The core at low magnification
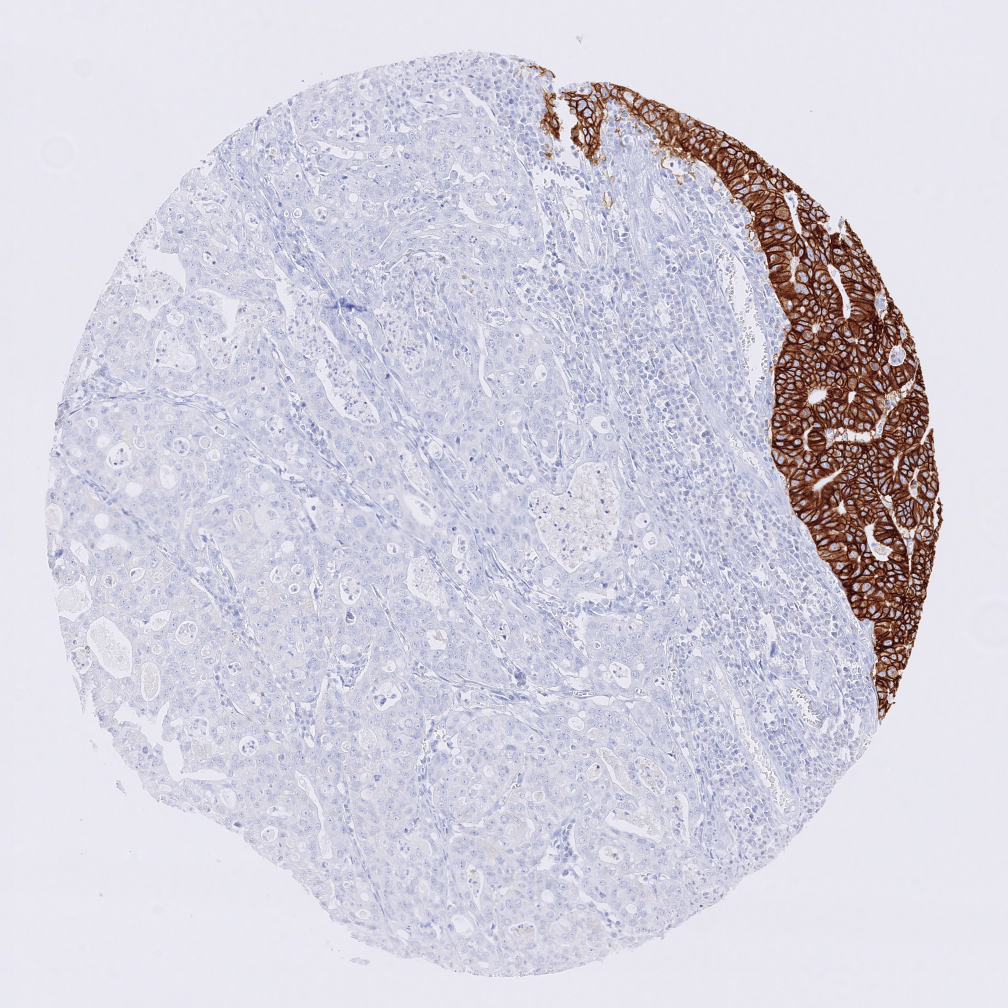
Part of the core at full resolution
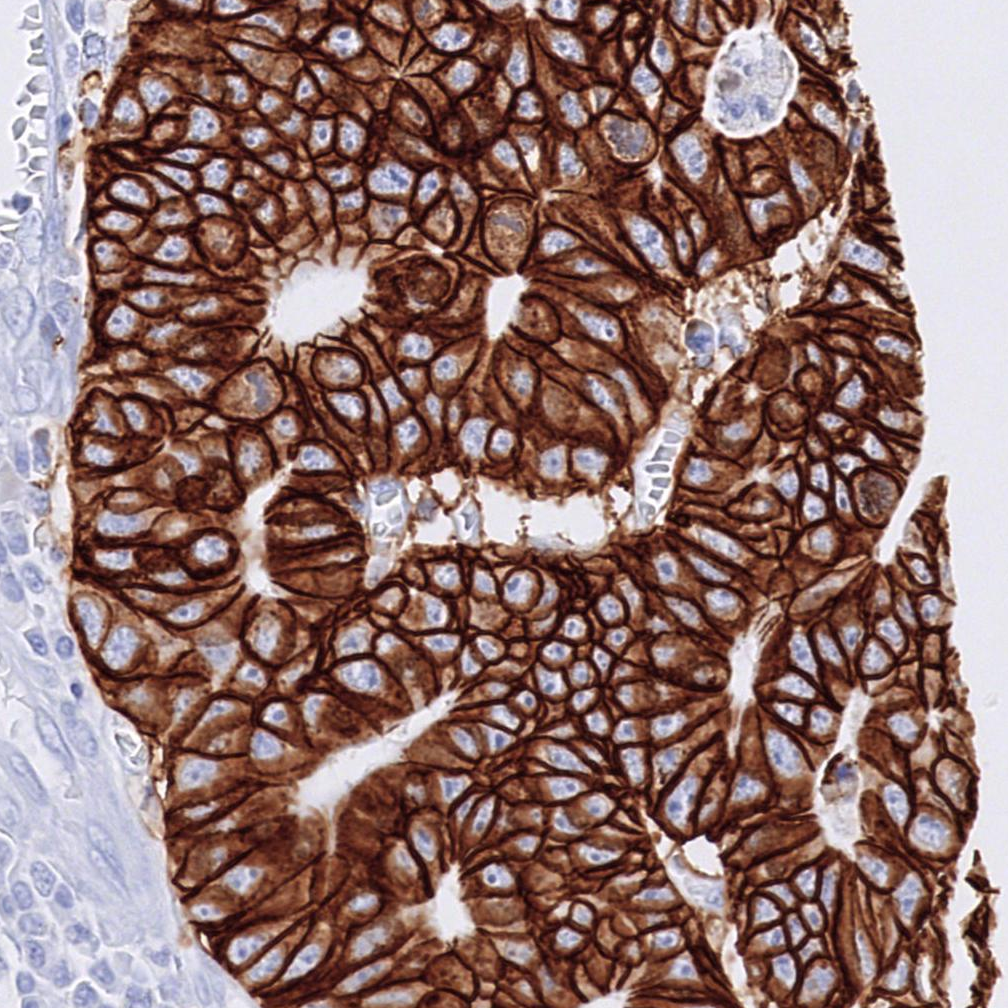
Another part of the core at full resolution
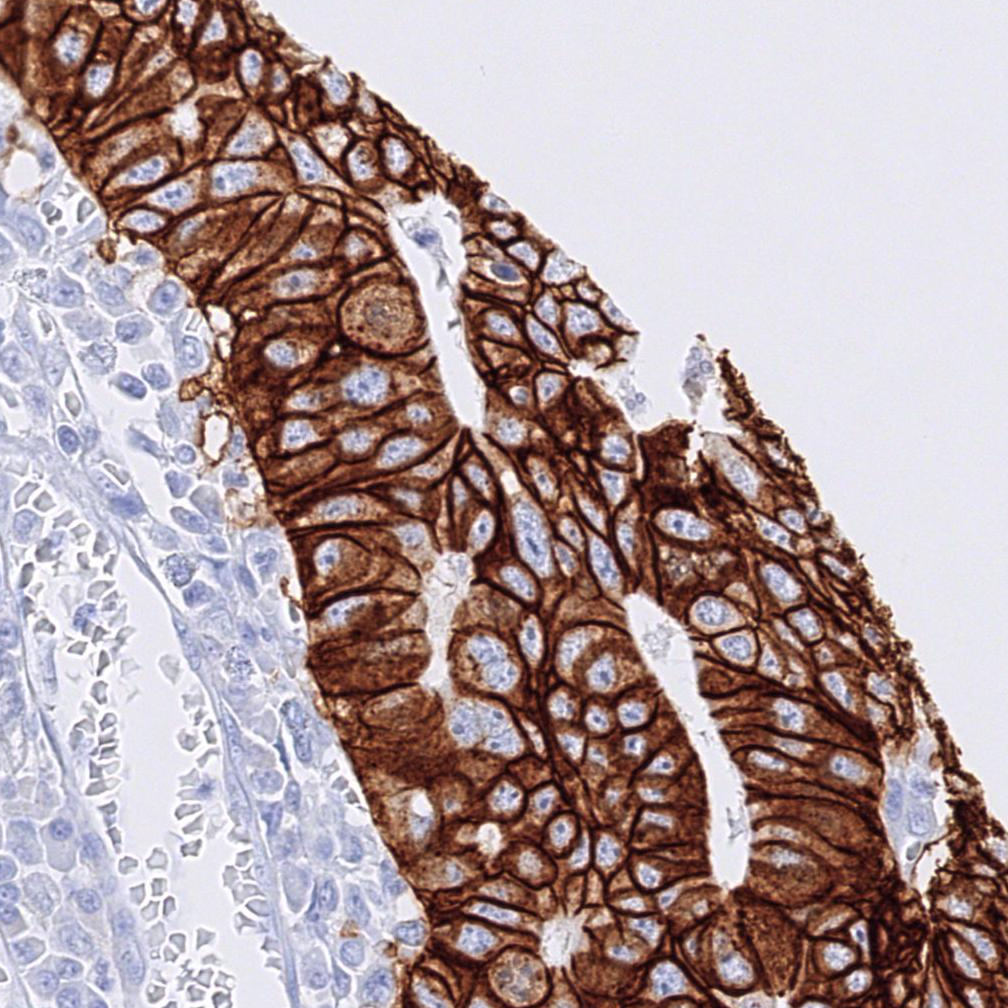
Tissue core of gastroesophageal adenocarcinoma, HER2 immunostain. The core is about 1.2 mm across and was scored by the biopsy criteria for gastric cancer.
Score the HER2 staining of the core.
Score 3+, which is positive.